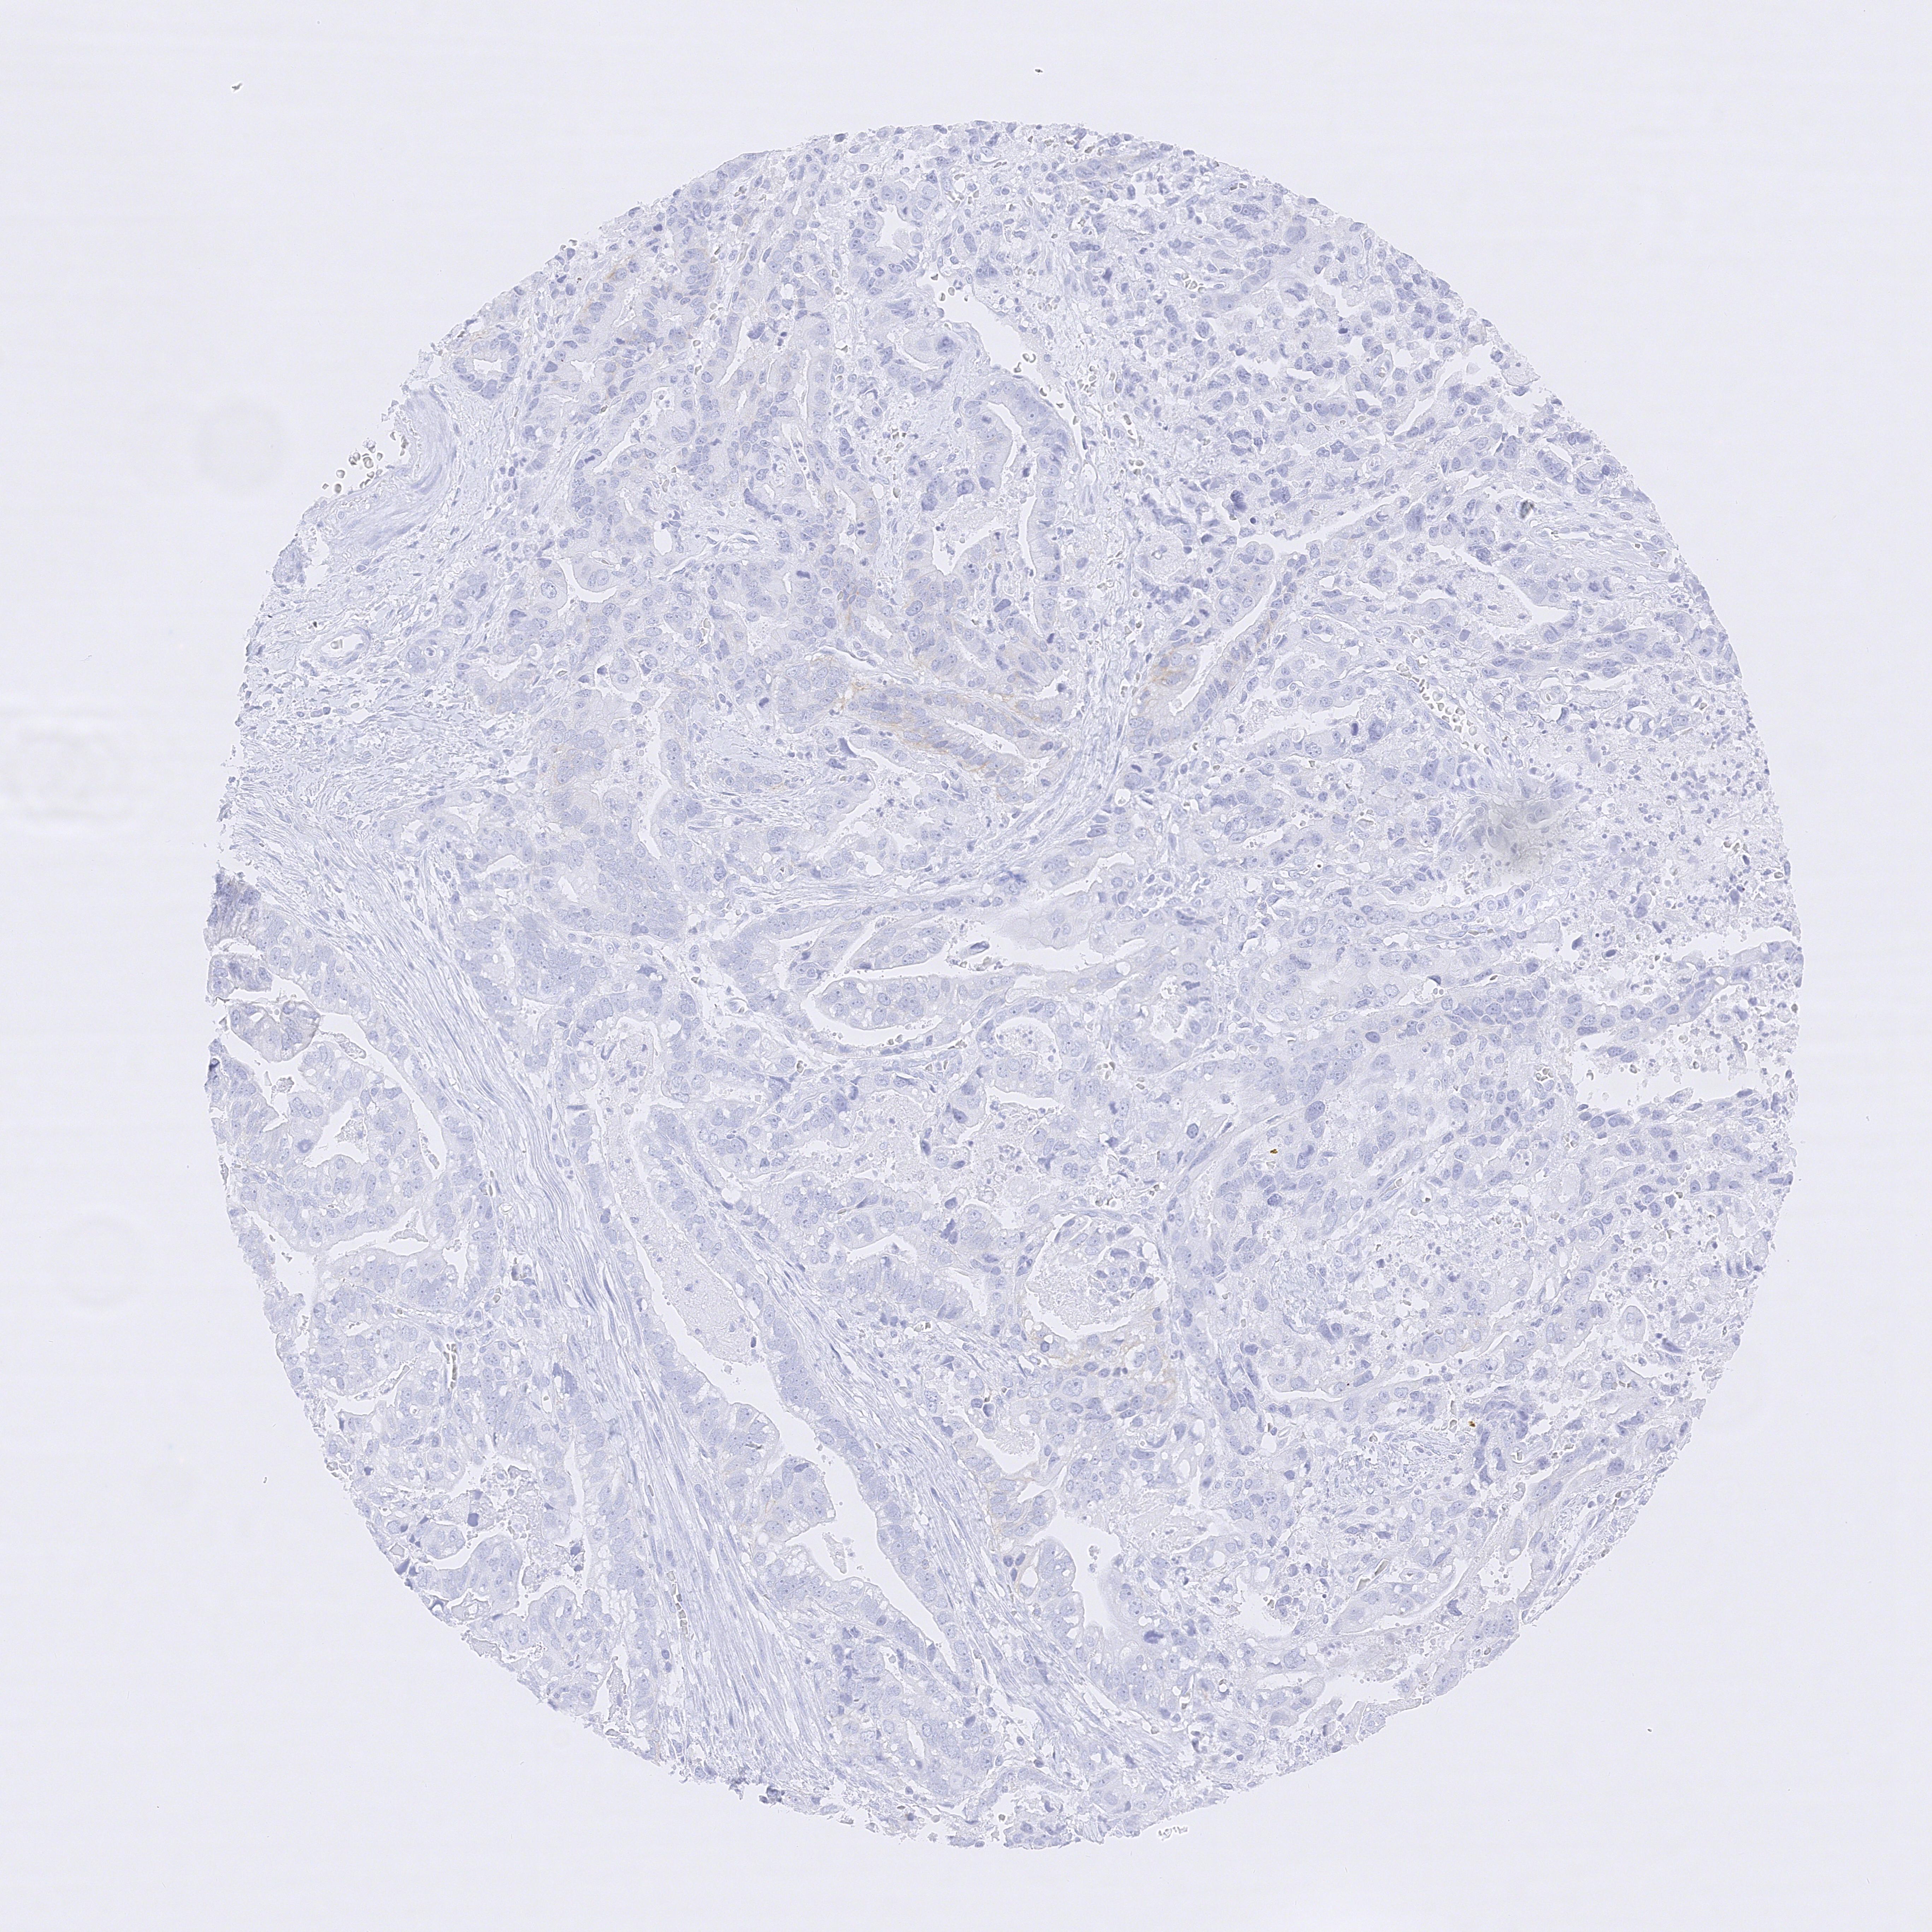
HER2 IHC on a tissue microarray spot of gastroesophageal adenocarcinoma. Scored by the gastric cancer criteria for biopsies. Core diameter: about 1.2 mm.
Score 0, which is negative.